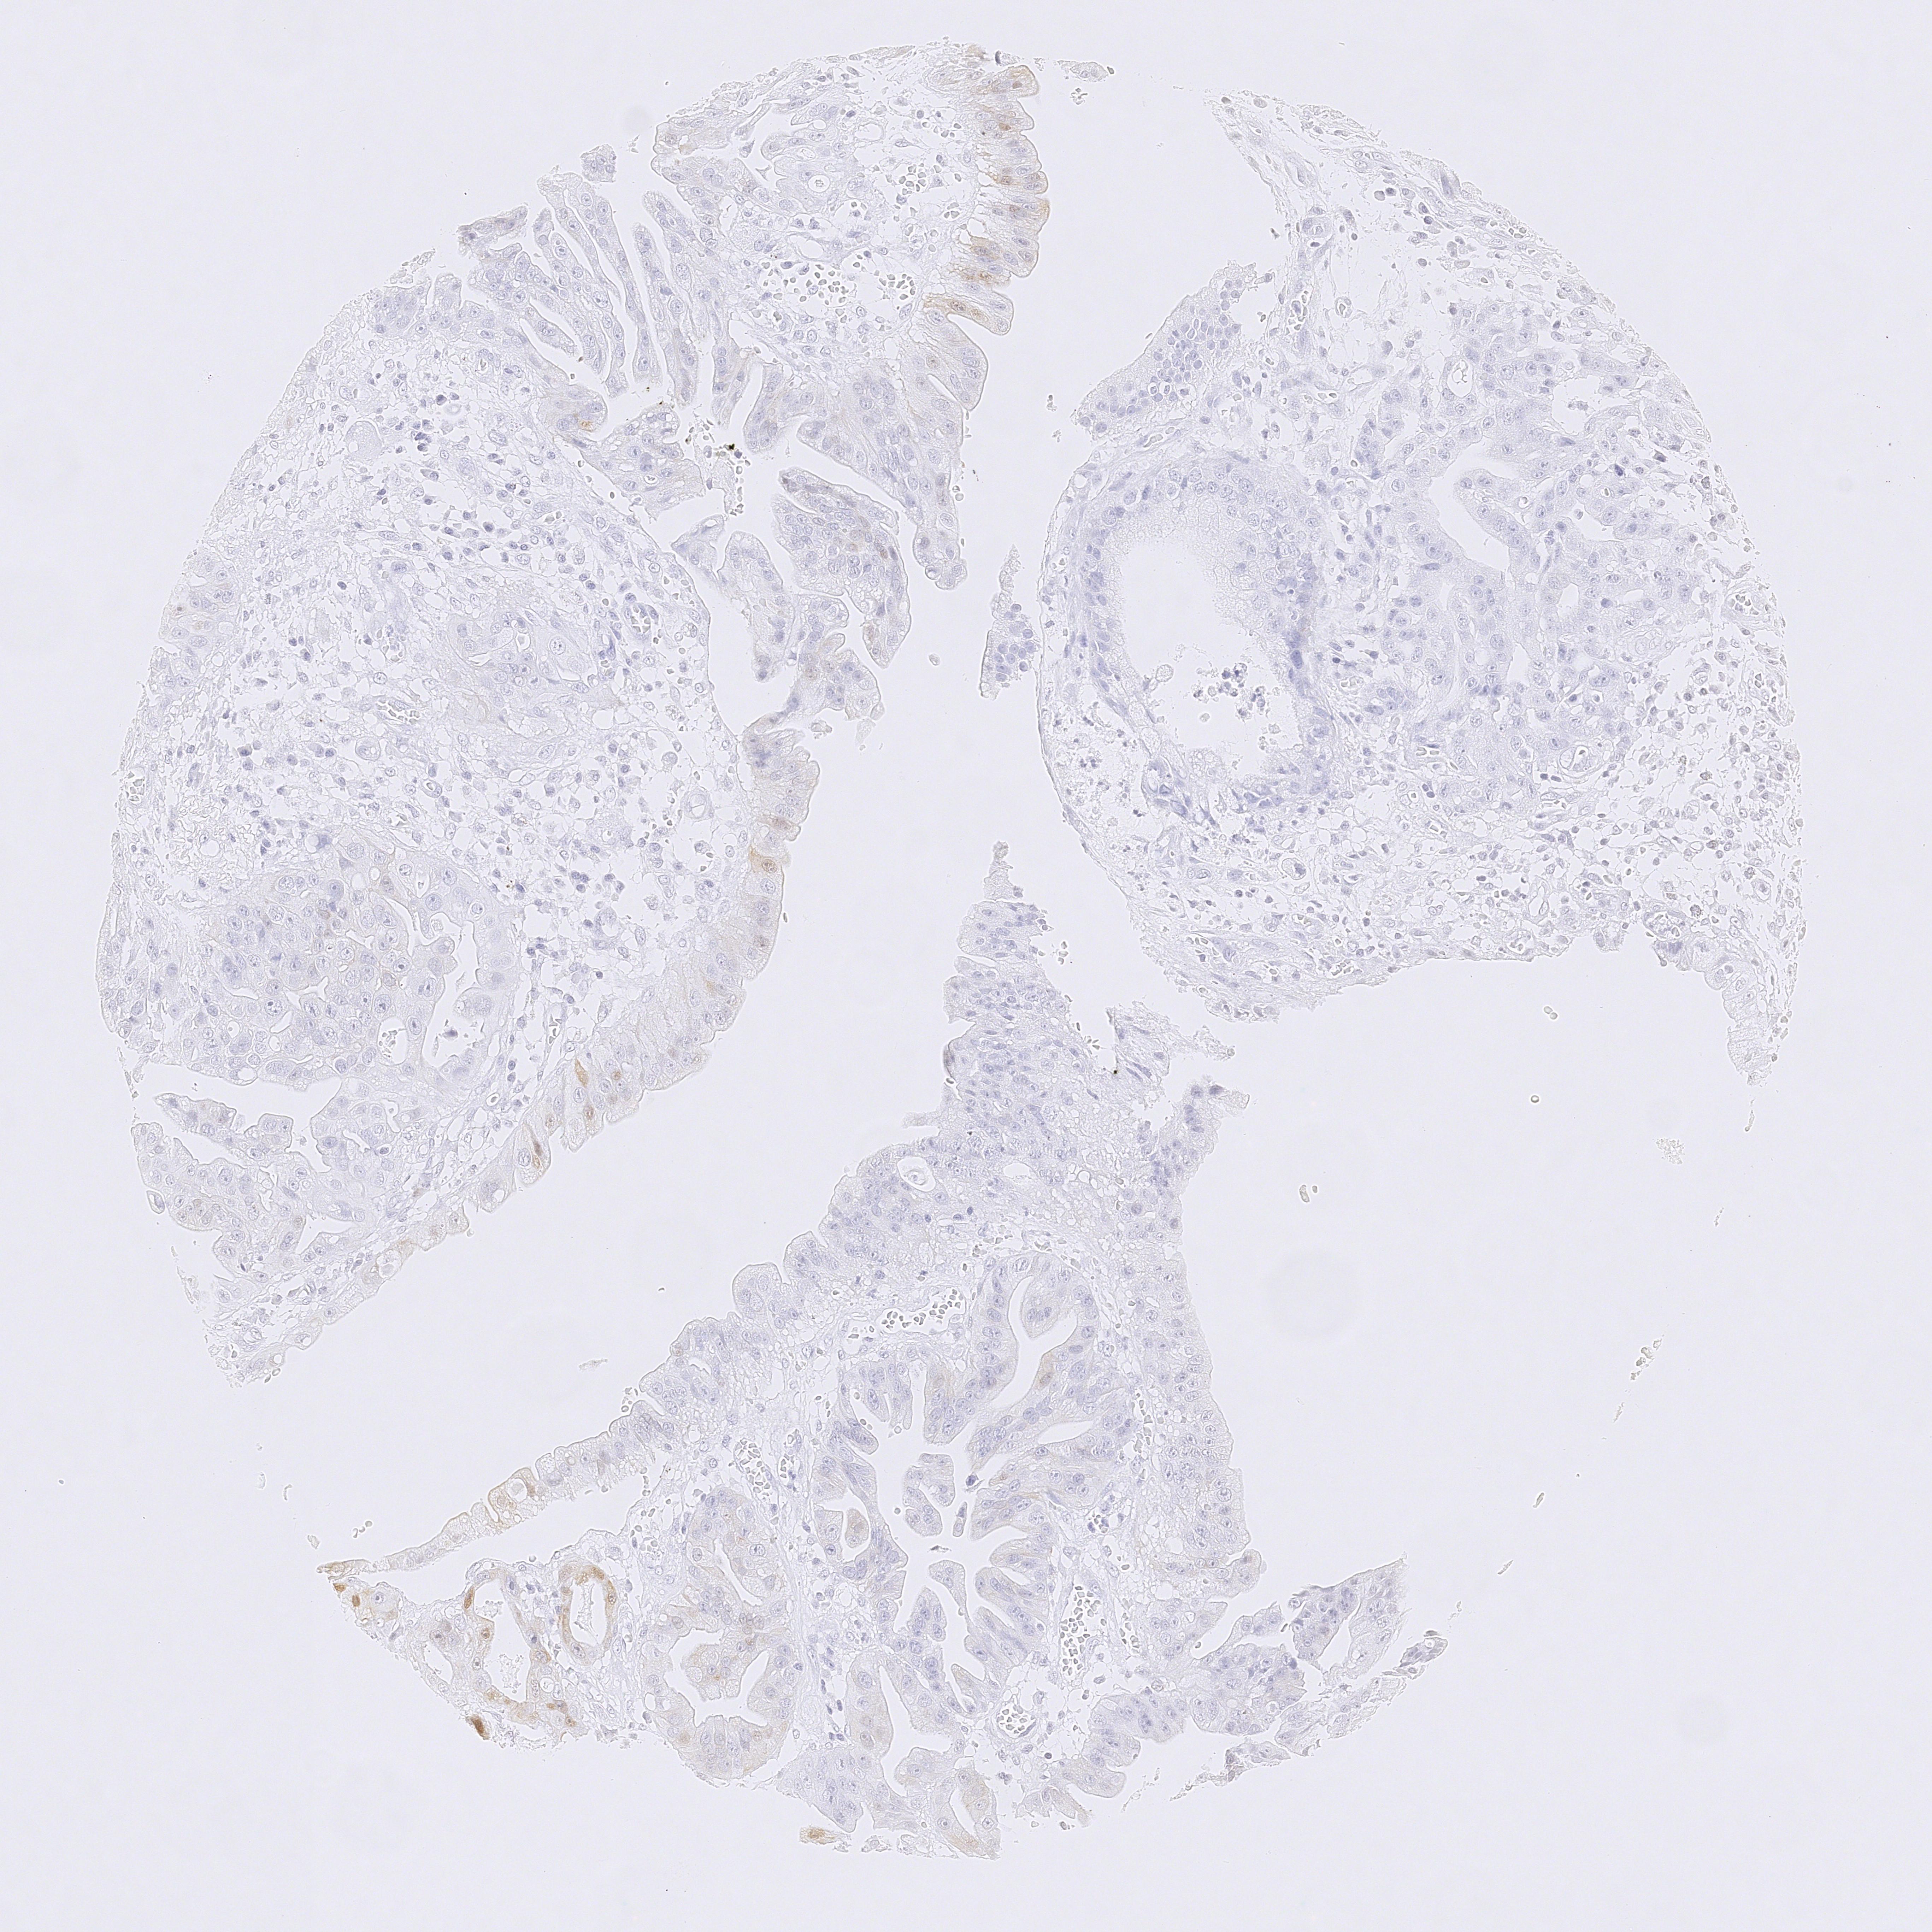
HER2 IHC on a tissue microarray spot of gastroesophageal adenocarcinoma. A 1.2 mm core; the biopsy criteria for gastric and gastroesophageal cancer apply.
HER2 IHC score: 0
Interpretation: negative